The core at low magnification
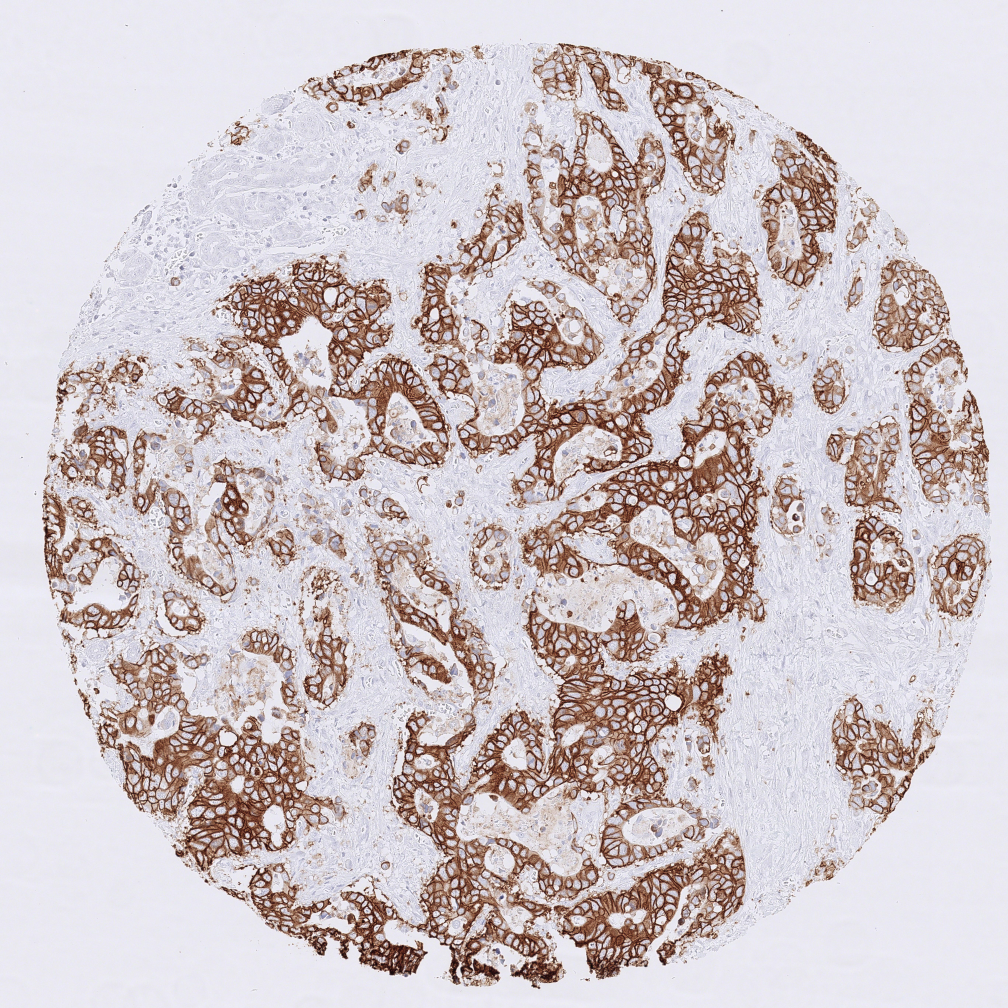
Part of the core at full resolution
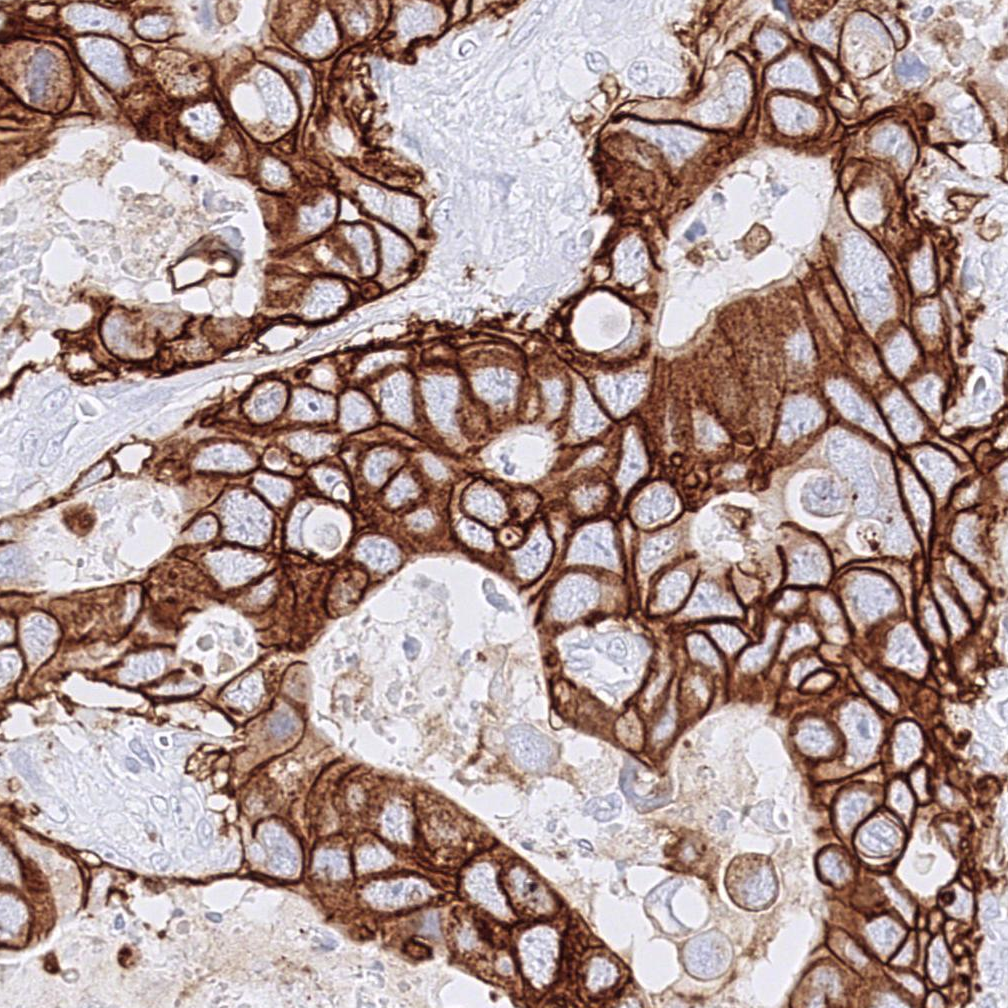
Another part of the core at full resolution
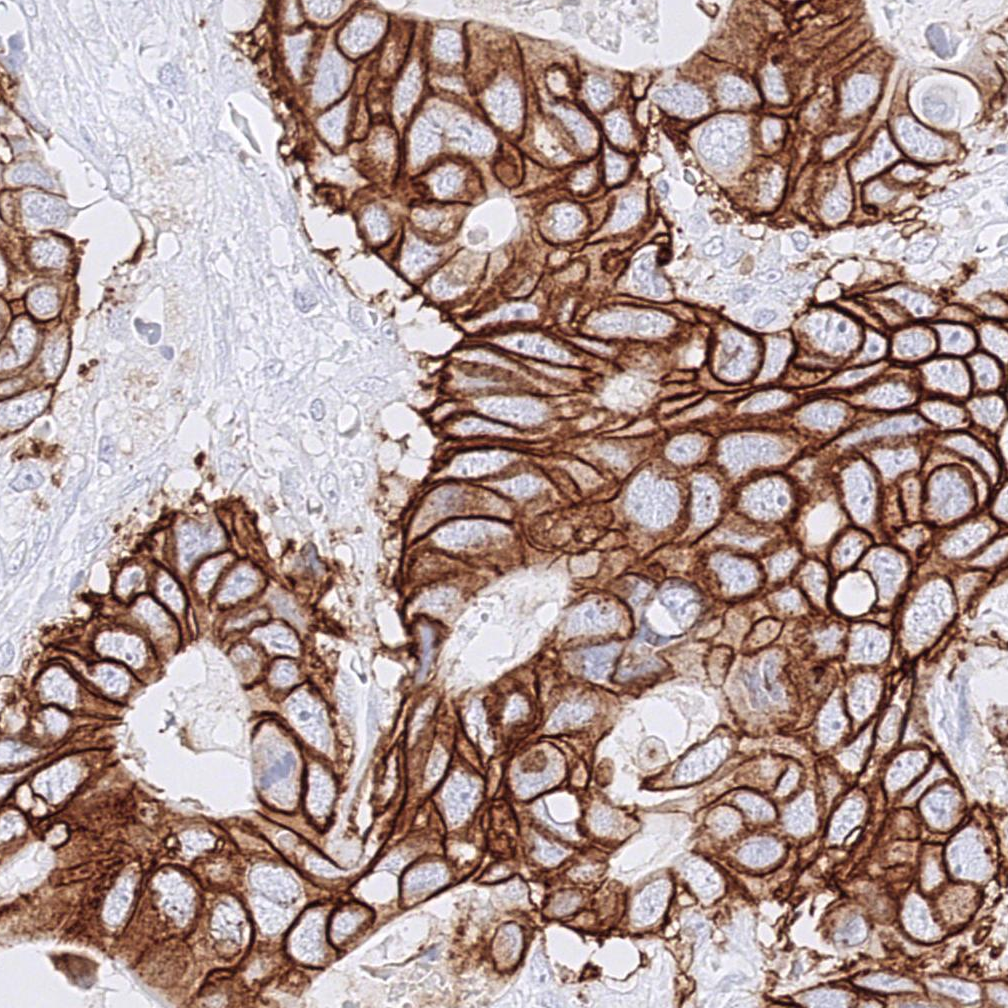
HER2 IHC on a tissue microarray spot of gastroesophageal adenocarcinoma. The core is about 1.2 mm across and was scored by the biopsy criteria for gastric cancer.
HER2 score: 3+
Interpretation: positive